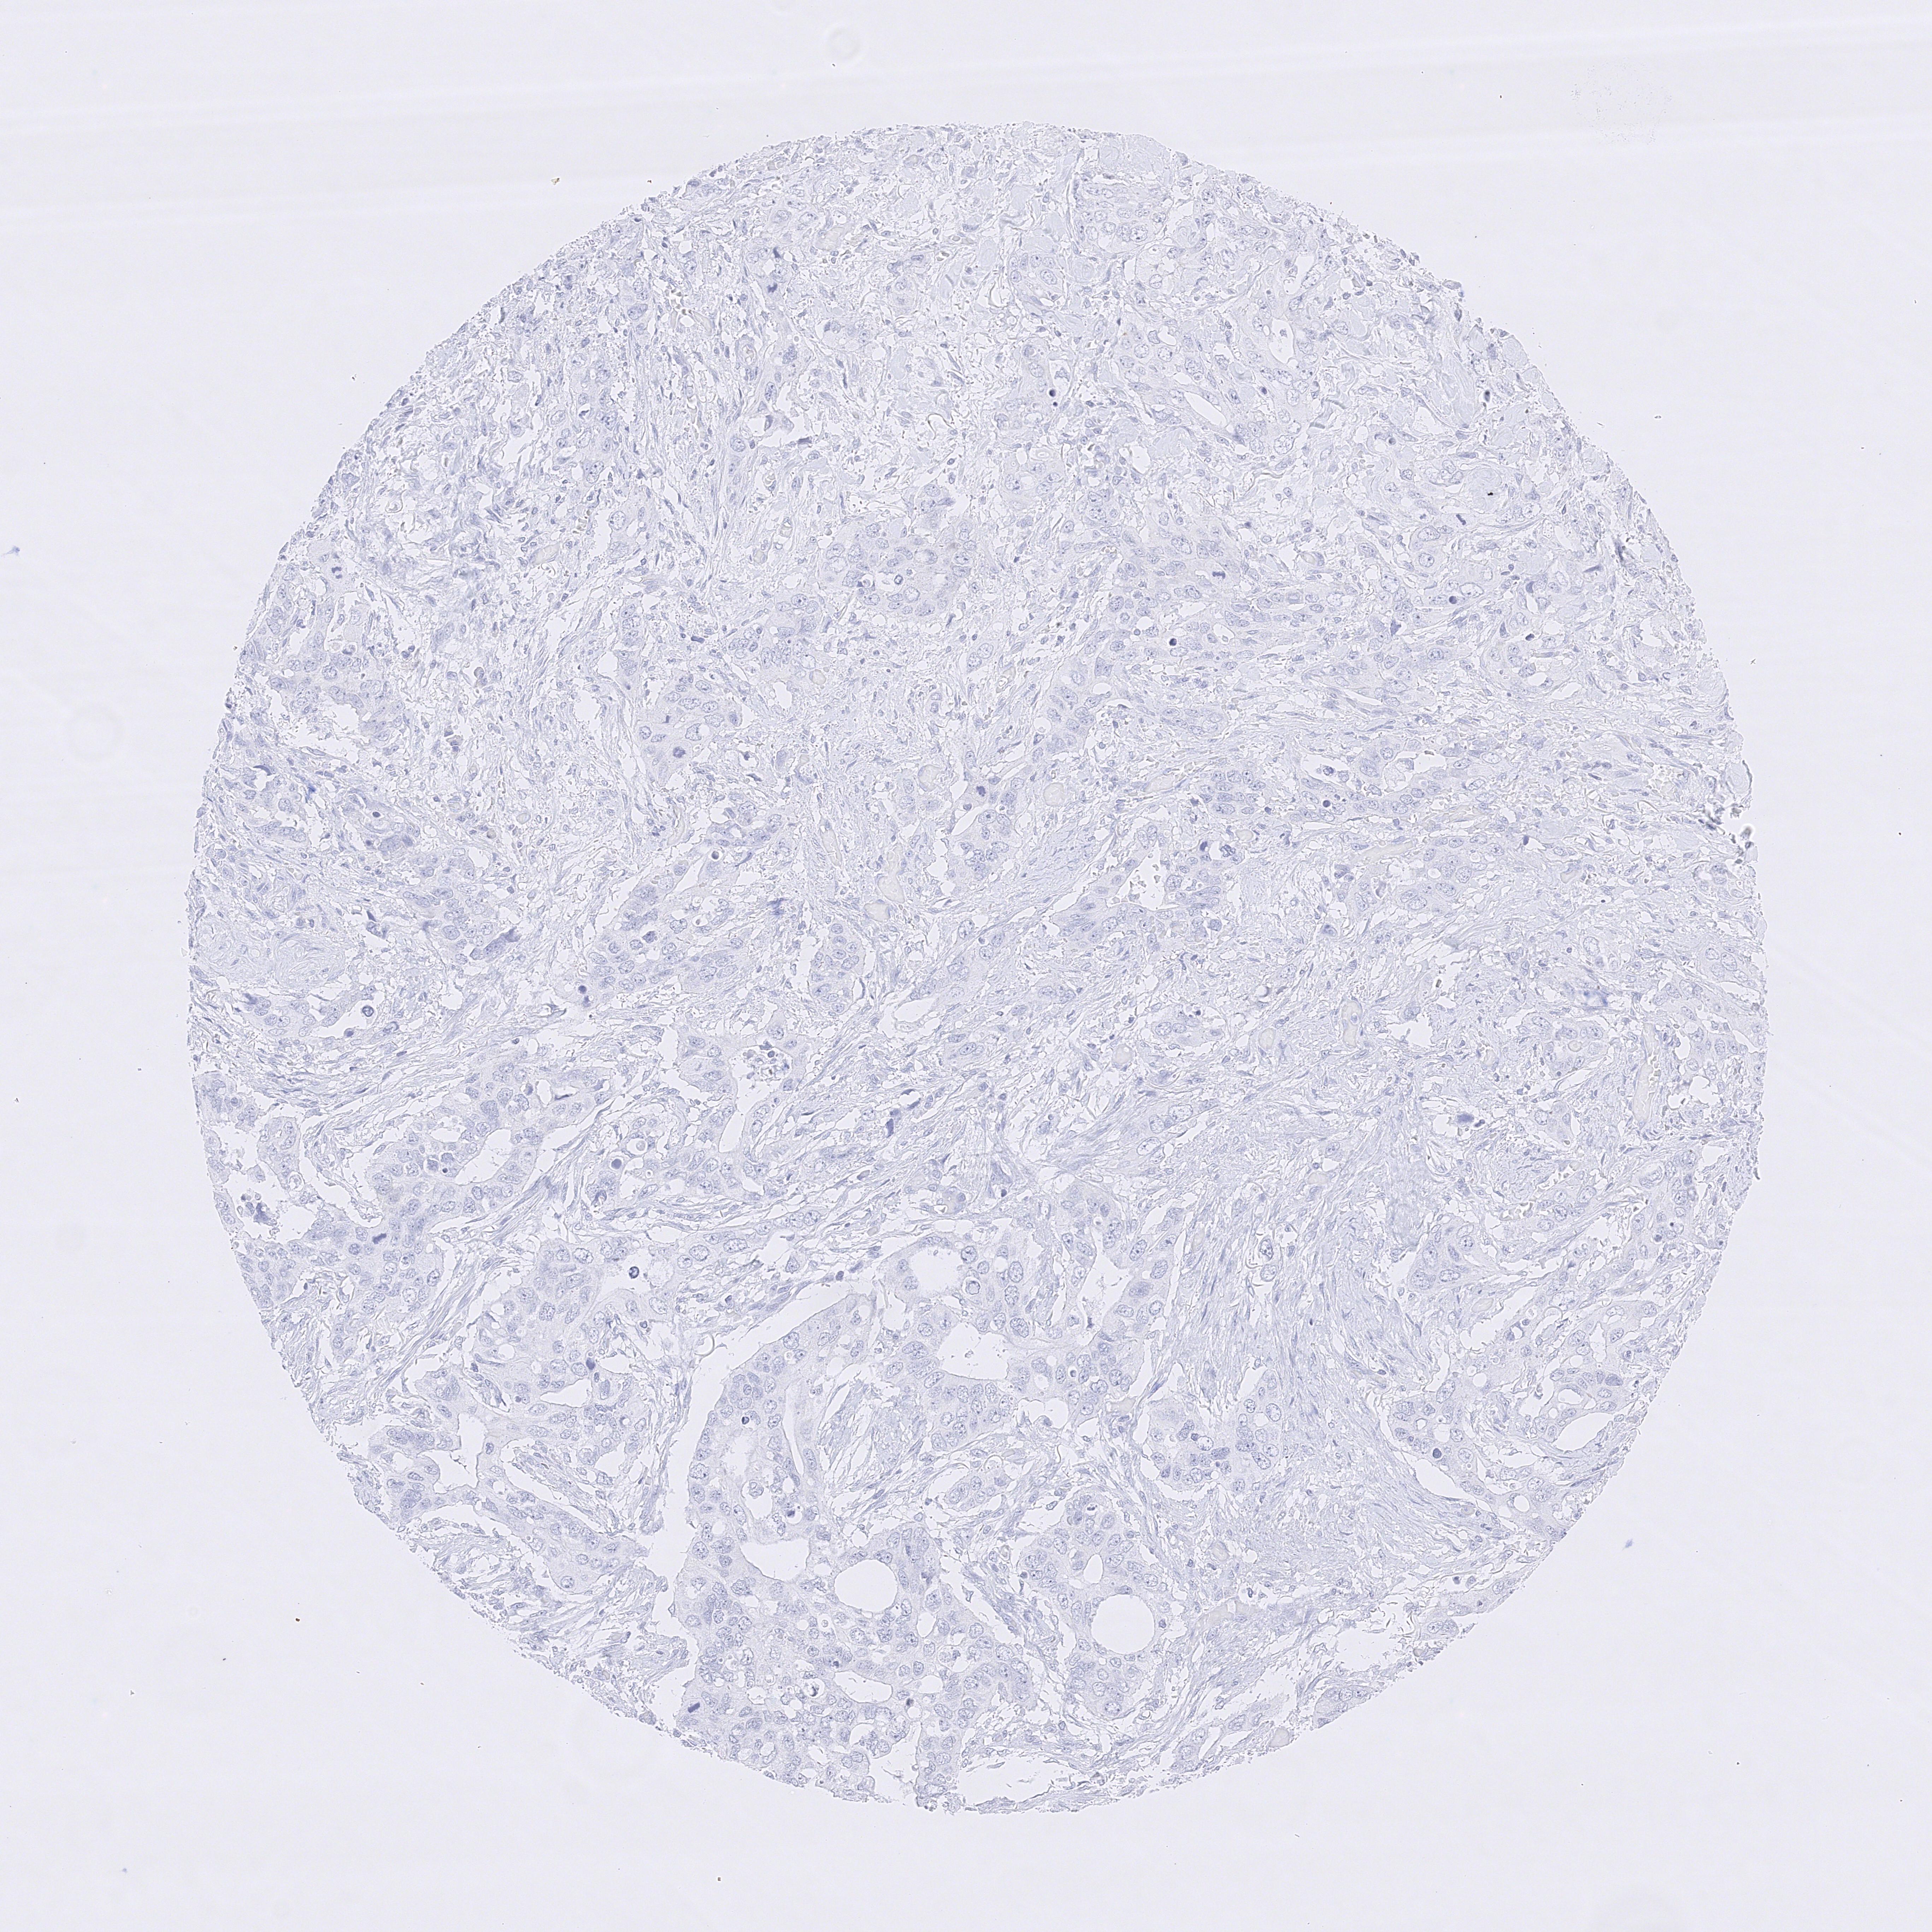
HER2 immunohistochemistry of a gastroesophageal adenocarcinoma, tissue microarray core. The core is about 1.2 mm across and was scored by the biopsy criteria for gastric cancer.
HER2 IHC score: 0
Interpretation: negative